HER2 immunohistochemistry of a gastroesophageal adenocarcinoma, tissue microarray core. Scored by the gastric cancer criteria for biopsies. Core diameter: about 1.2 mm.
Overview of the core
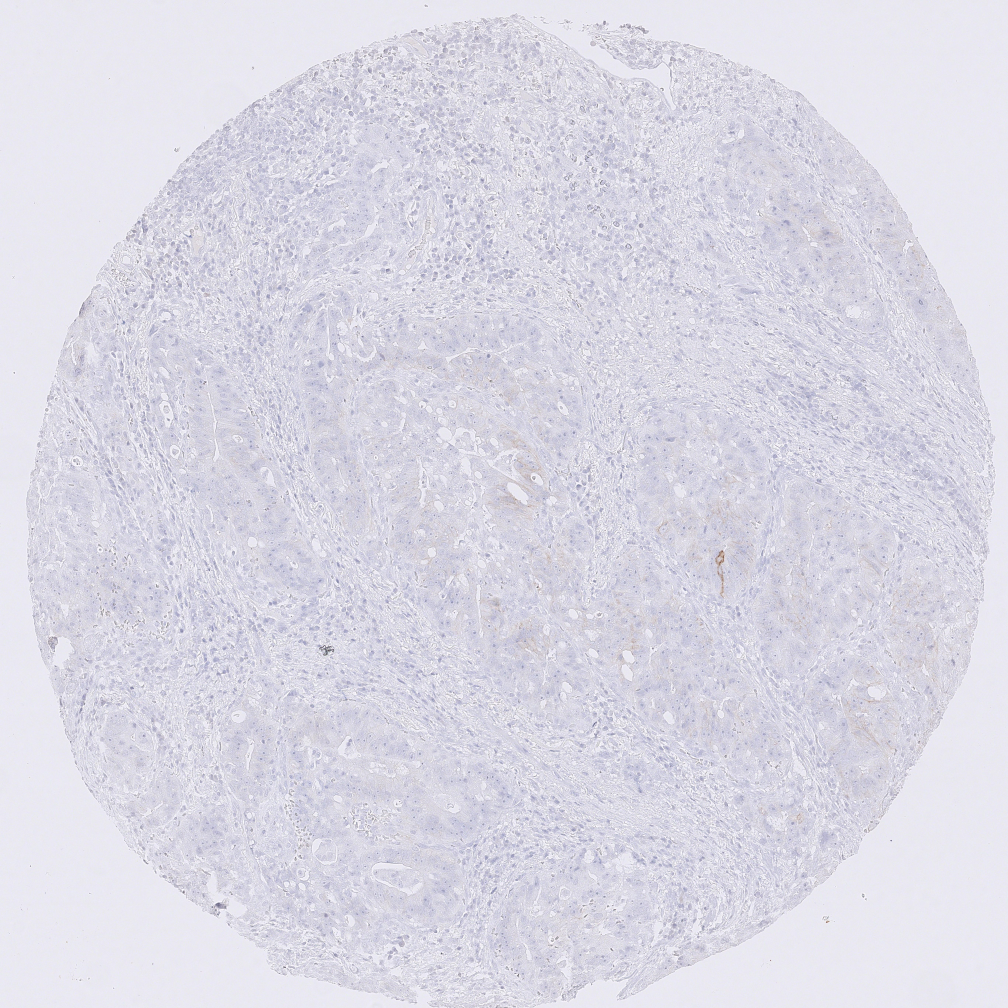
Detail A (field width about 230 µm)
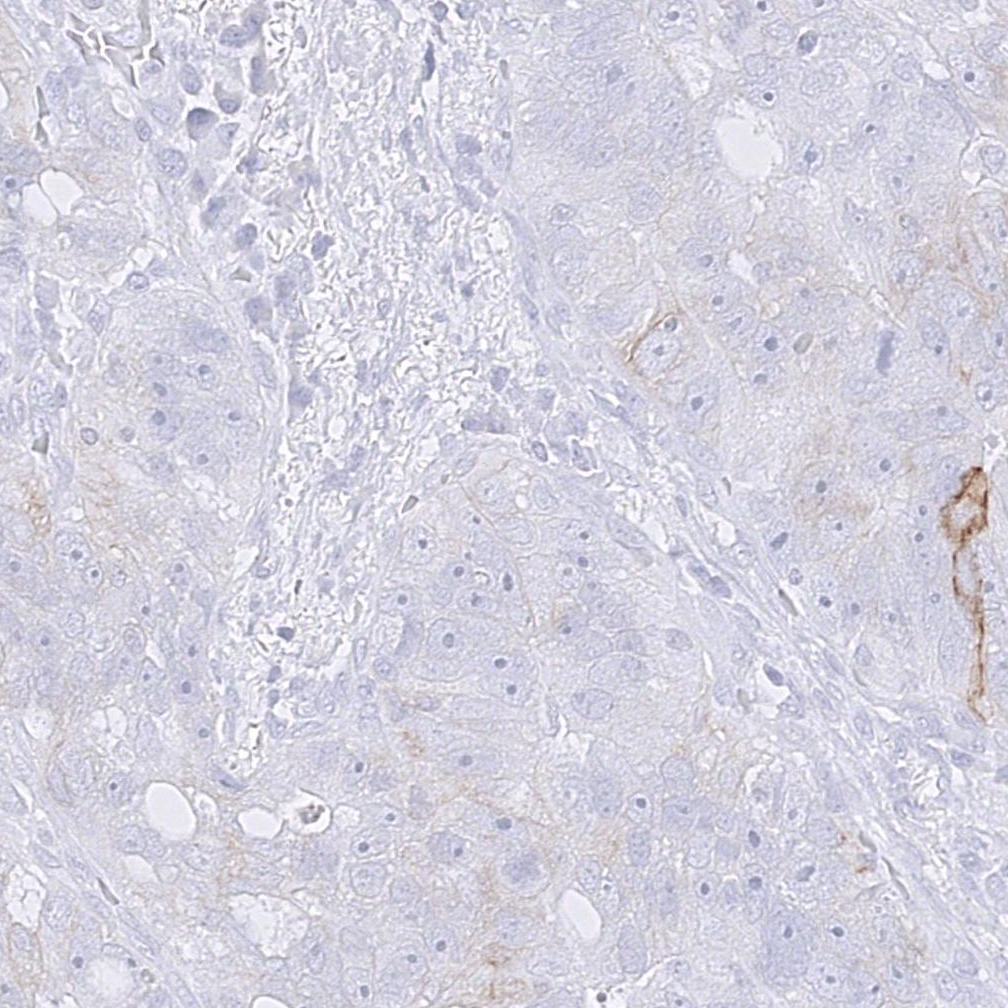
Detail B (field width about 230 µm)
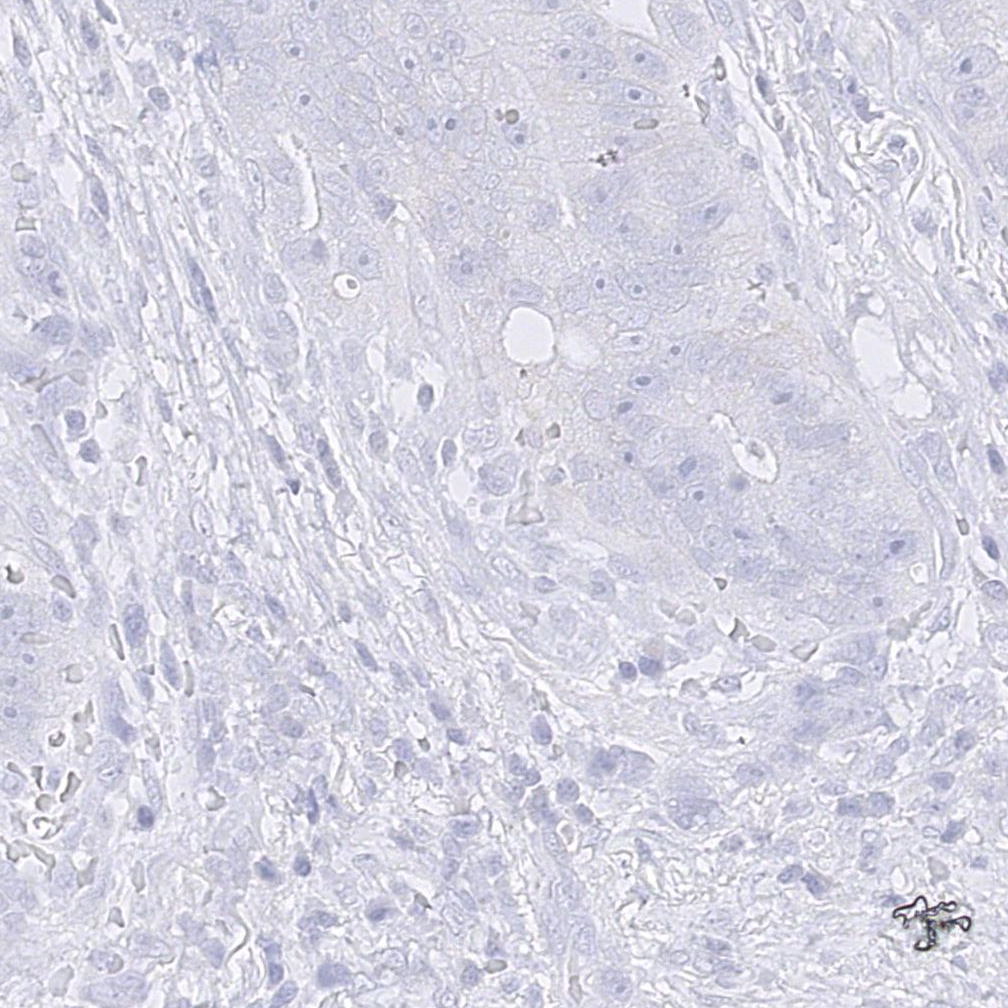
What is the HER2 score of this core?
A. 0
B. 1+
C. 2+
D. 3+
A. 0